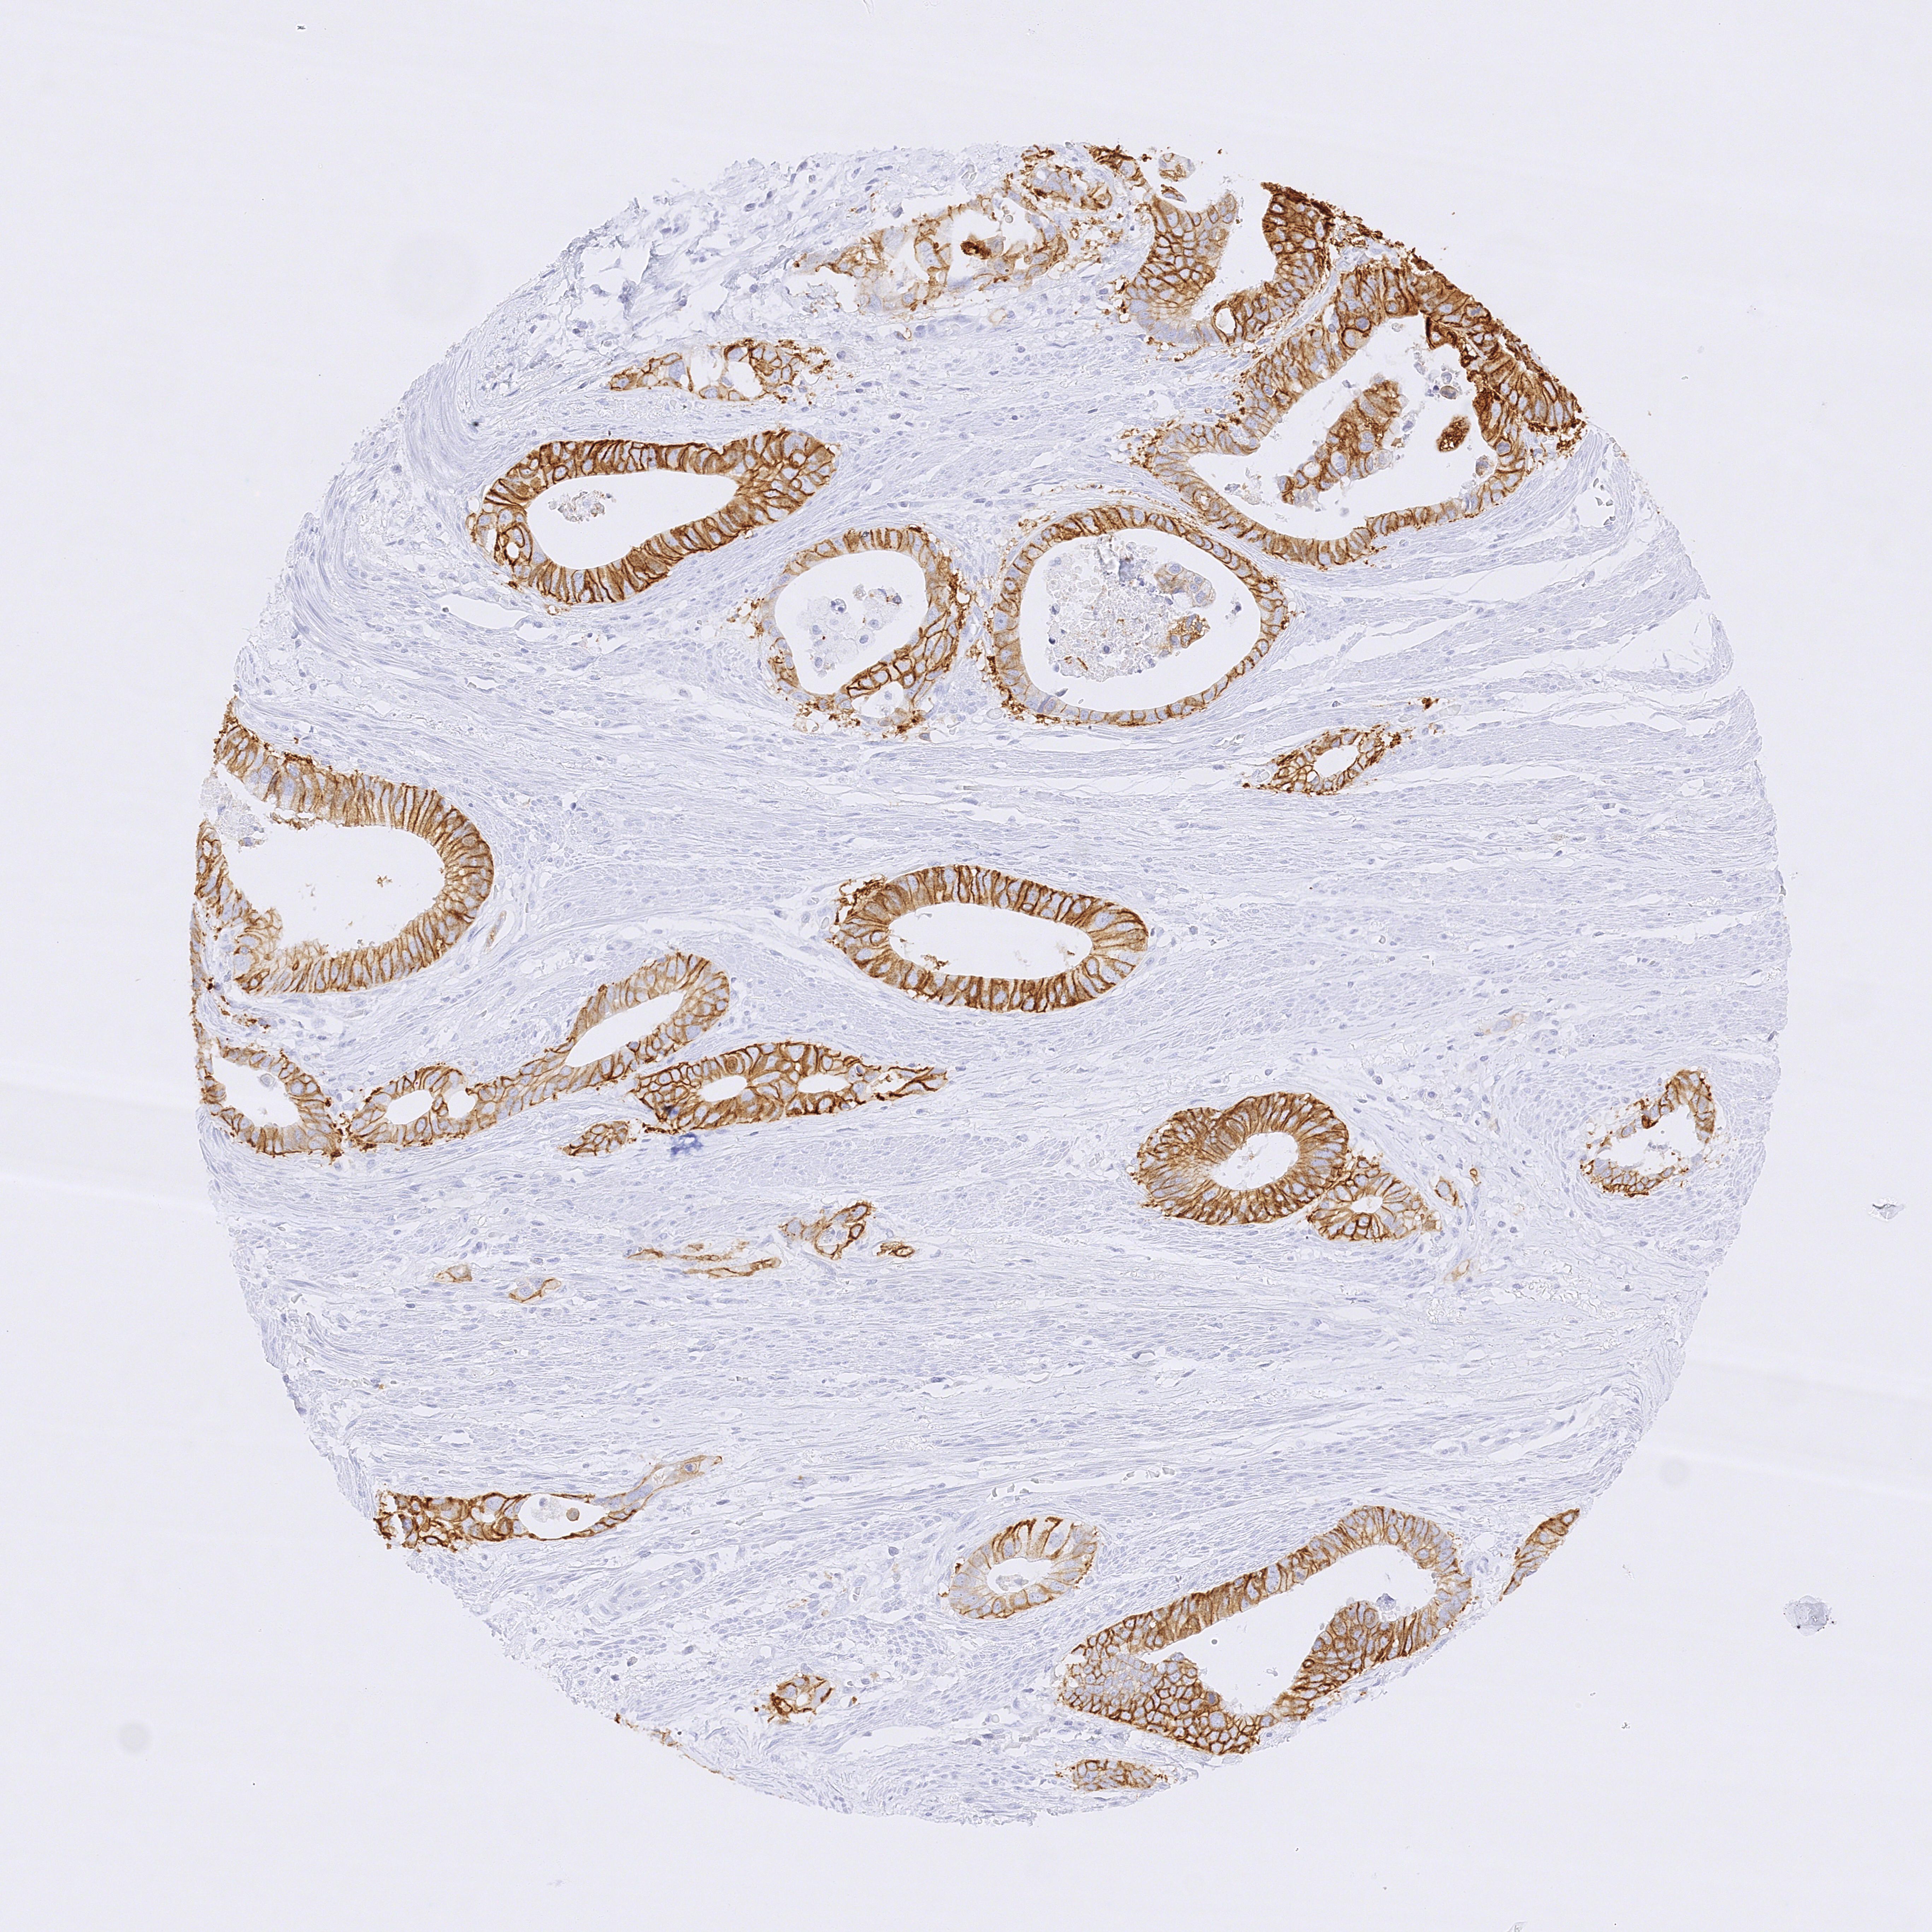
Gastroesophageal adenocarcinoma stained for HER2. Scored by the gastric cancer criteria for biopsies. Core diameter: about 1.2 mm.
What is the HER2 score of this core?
IHC score 3+, defined as strong complete, basolateral or lateral membrane staining in a group of at least 5 tumor cells. The result is positive.